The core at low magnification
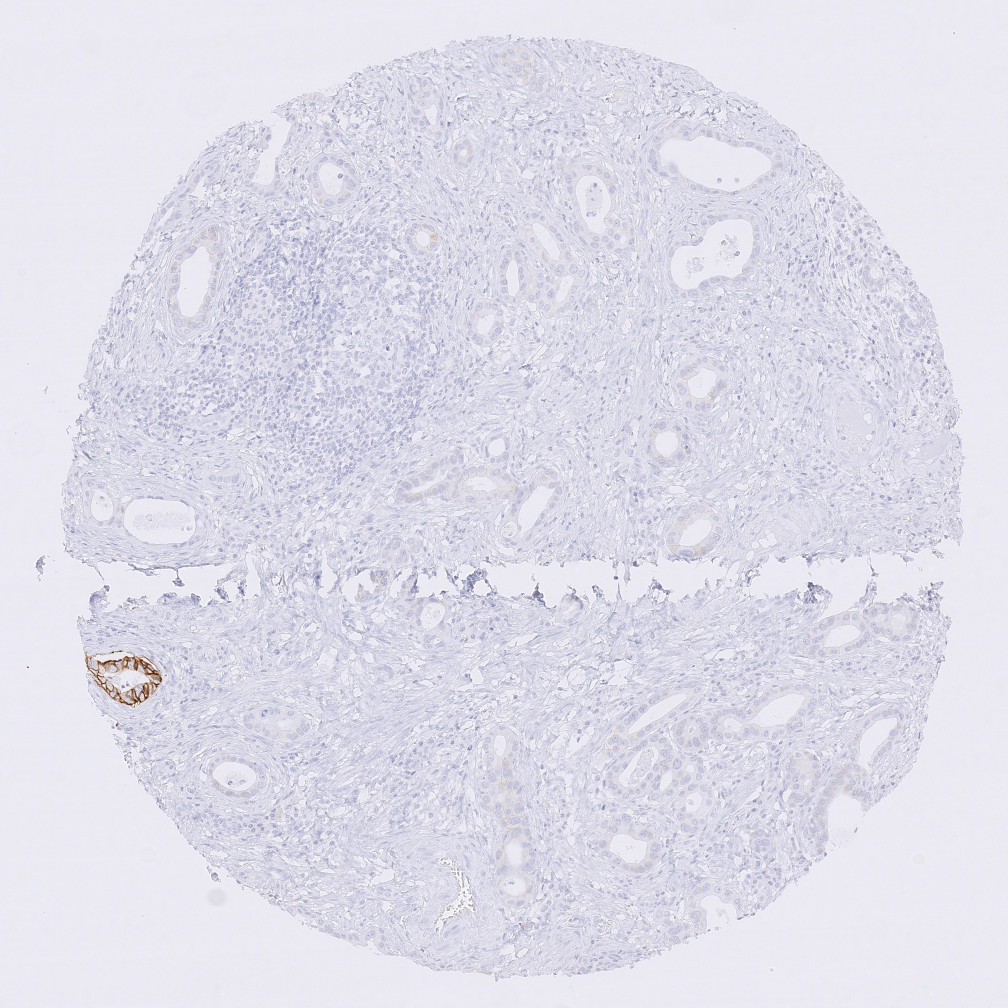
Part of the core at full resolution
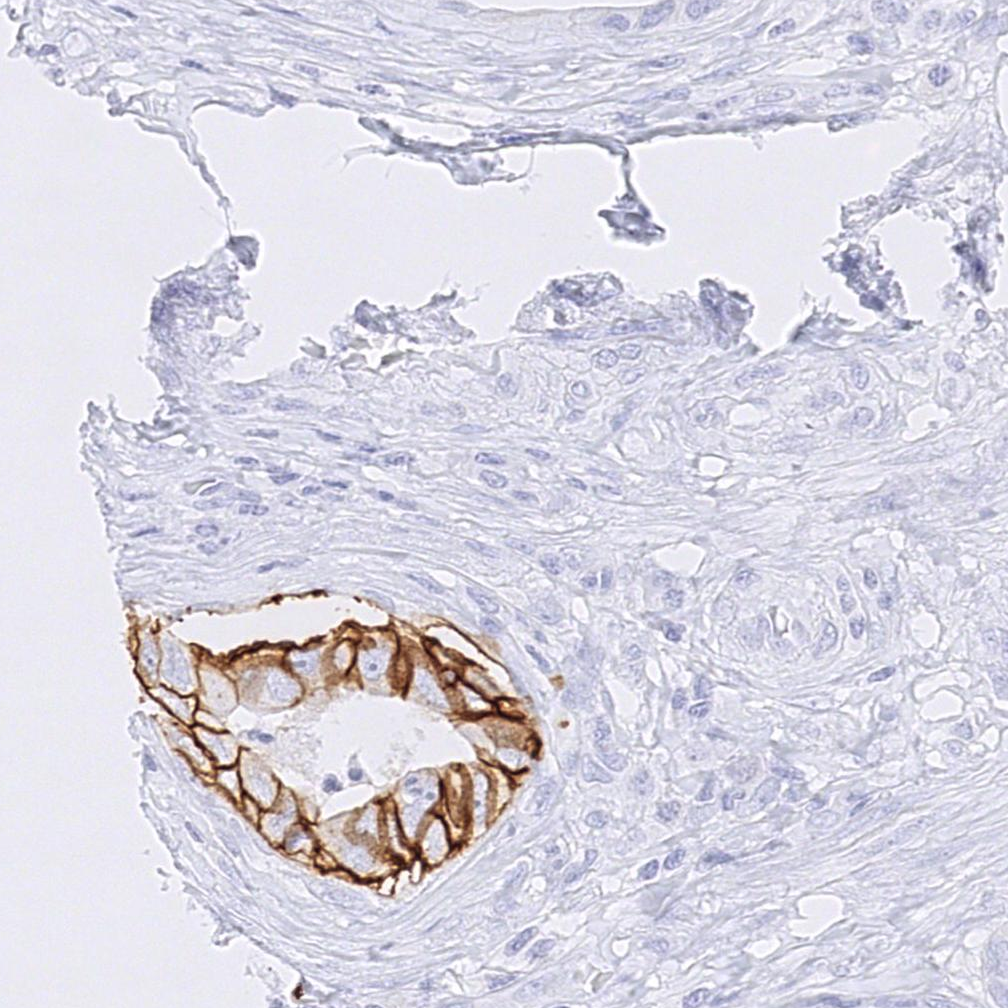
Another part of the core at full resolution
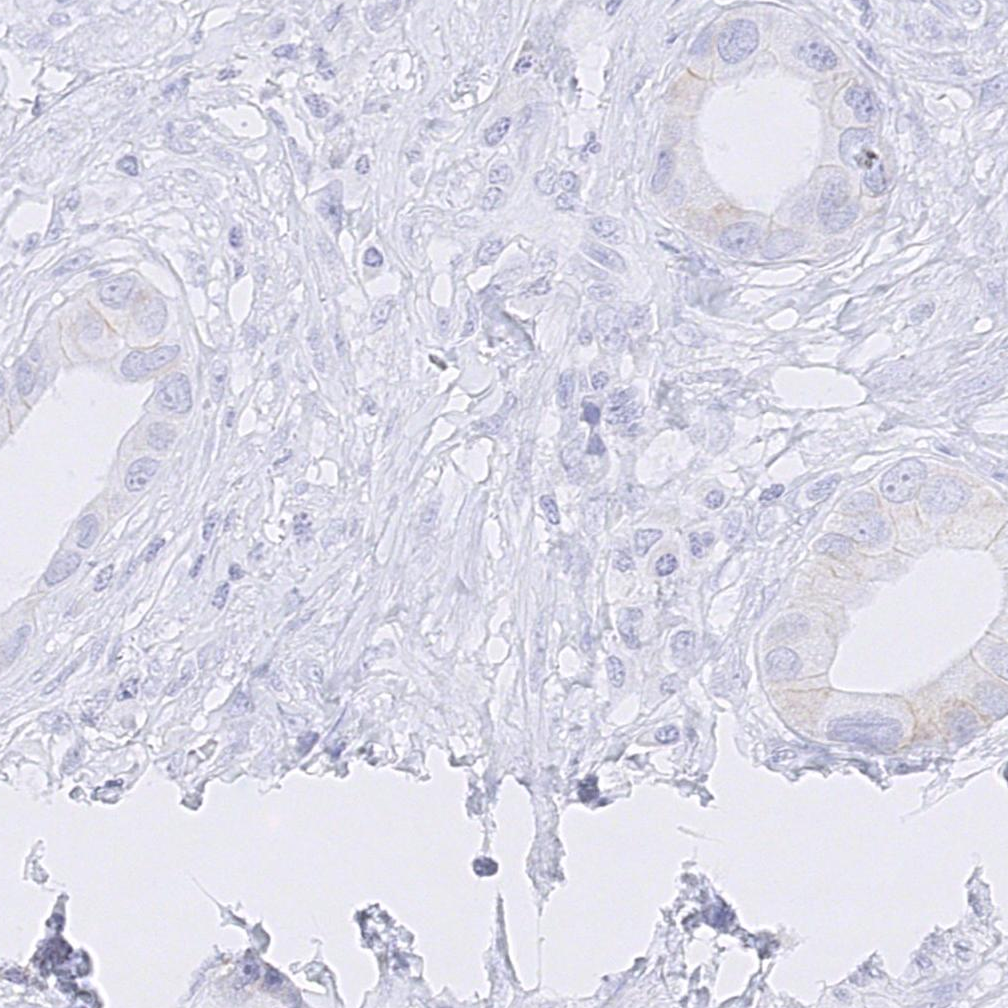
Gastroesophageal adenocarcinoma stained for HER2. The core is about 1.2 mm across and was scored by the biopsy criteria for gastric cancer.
IHC score: 3+
Interpretation: positive